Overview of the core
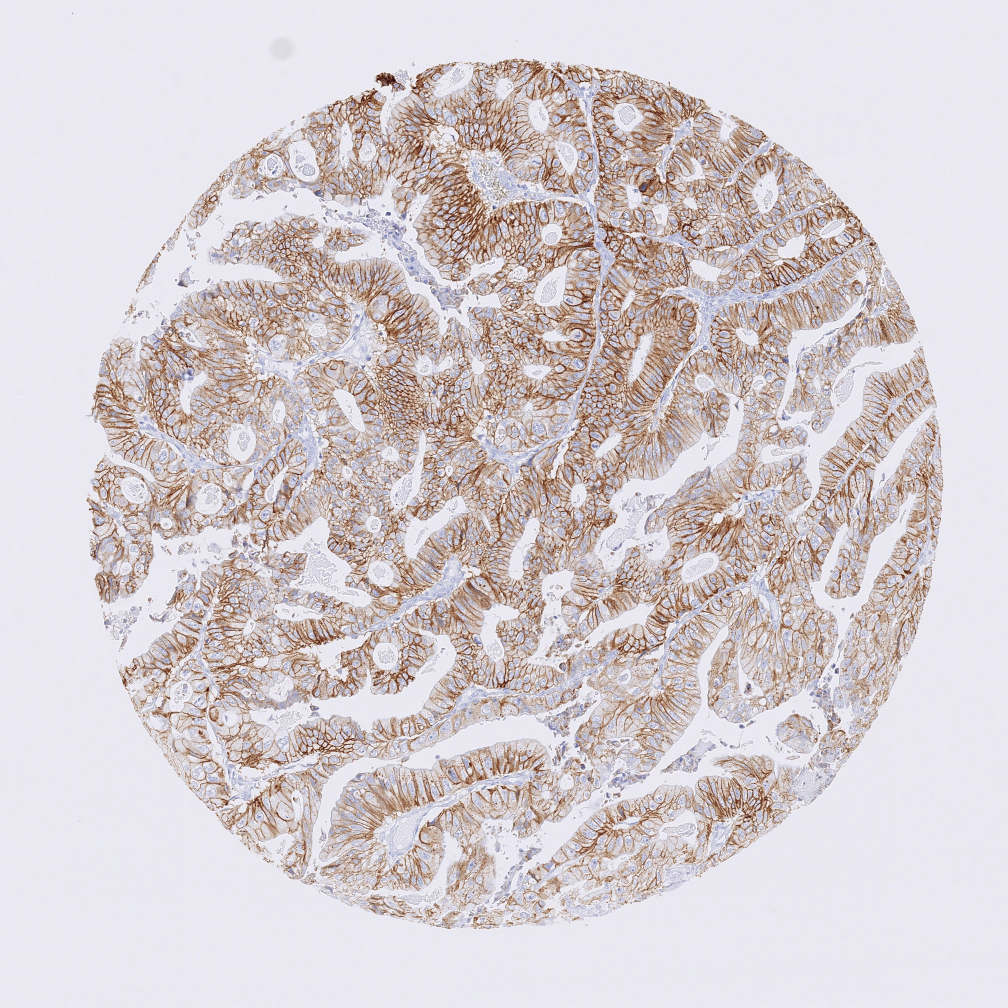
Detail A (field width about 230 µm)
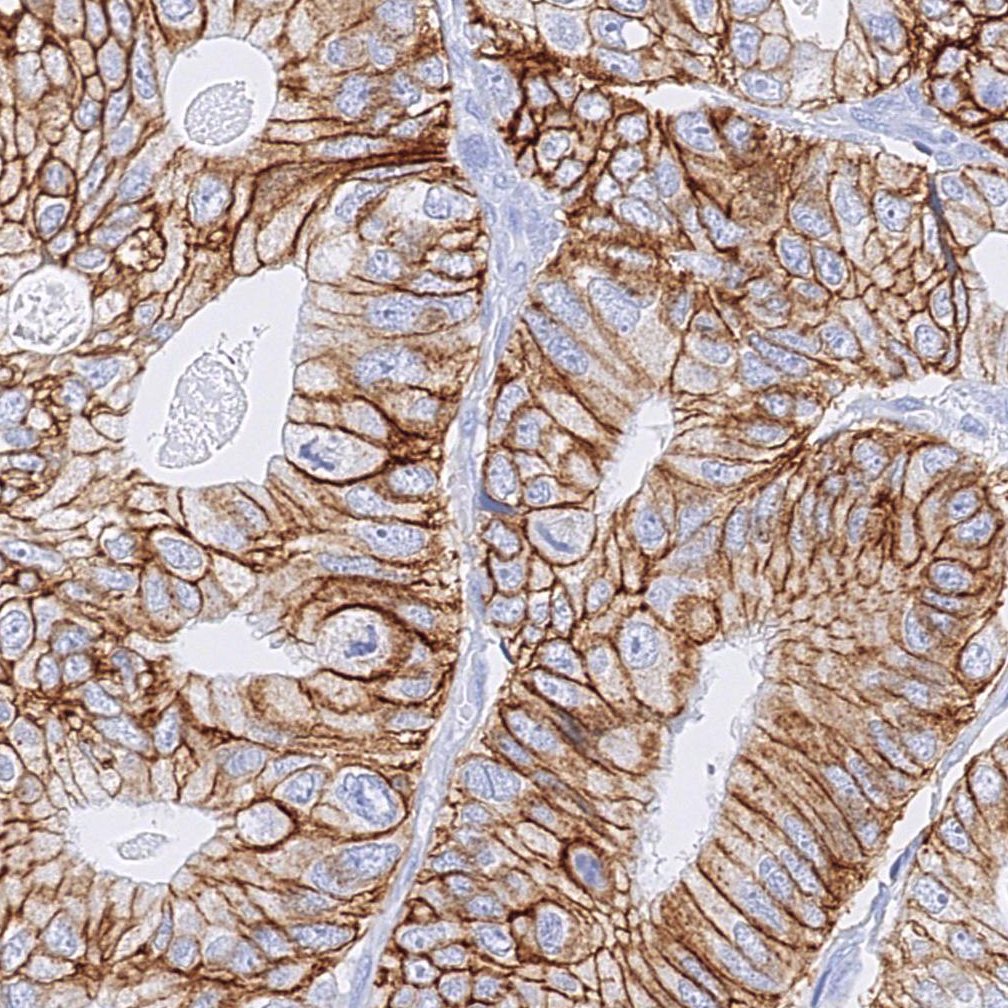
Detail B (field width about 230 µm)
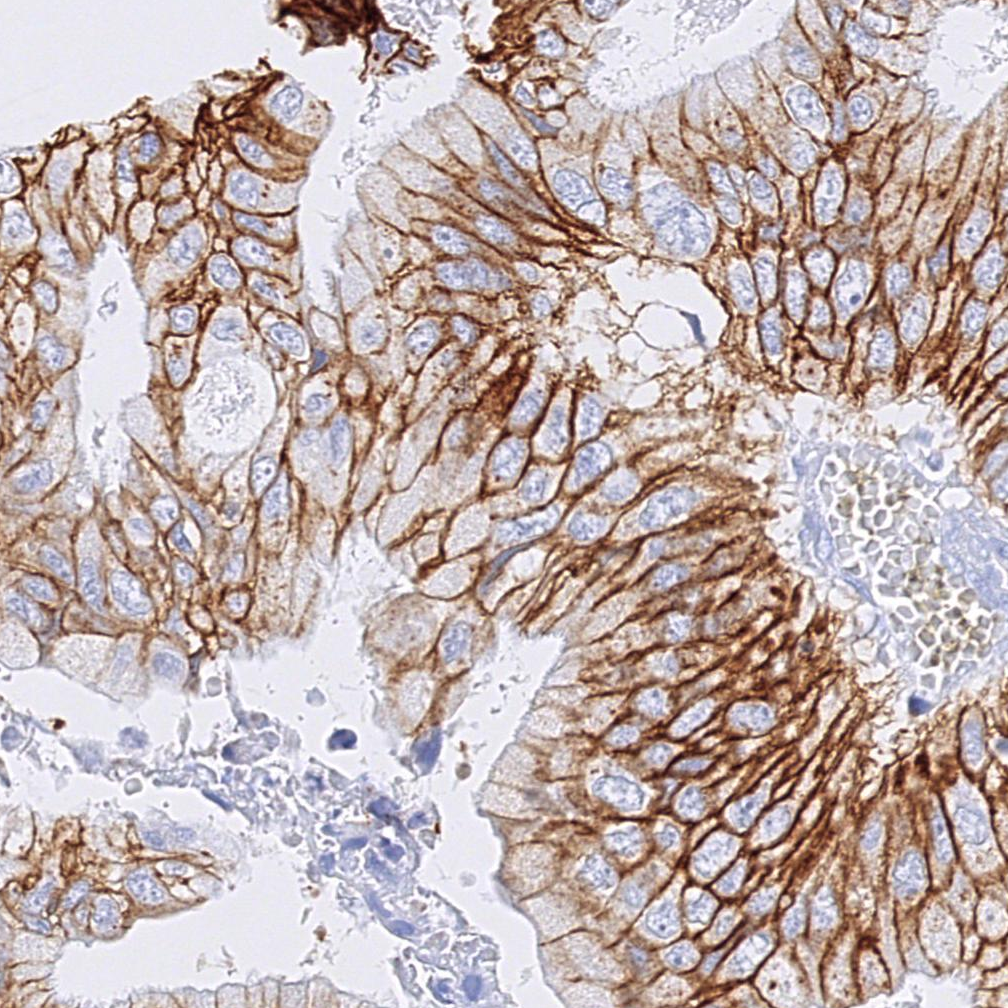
HER2 immunohistochemistry of a gastroesophageal adenocarcinoma, tissue microarray core.
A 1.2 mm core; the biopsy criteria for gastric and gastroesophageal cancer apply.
IHC score: 3+
Interpretation: positive